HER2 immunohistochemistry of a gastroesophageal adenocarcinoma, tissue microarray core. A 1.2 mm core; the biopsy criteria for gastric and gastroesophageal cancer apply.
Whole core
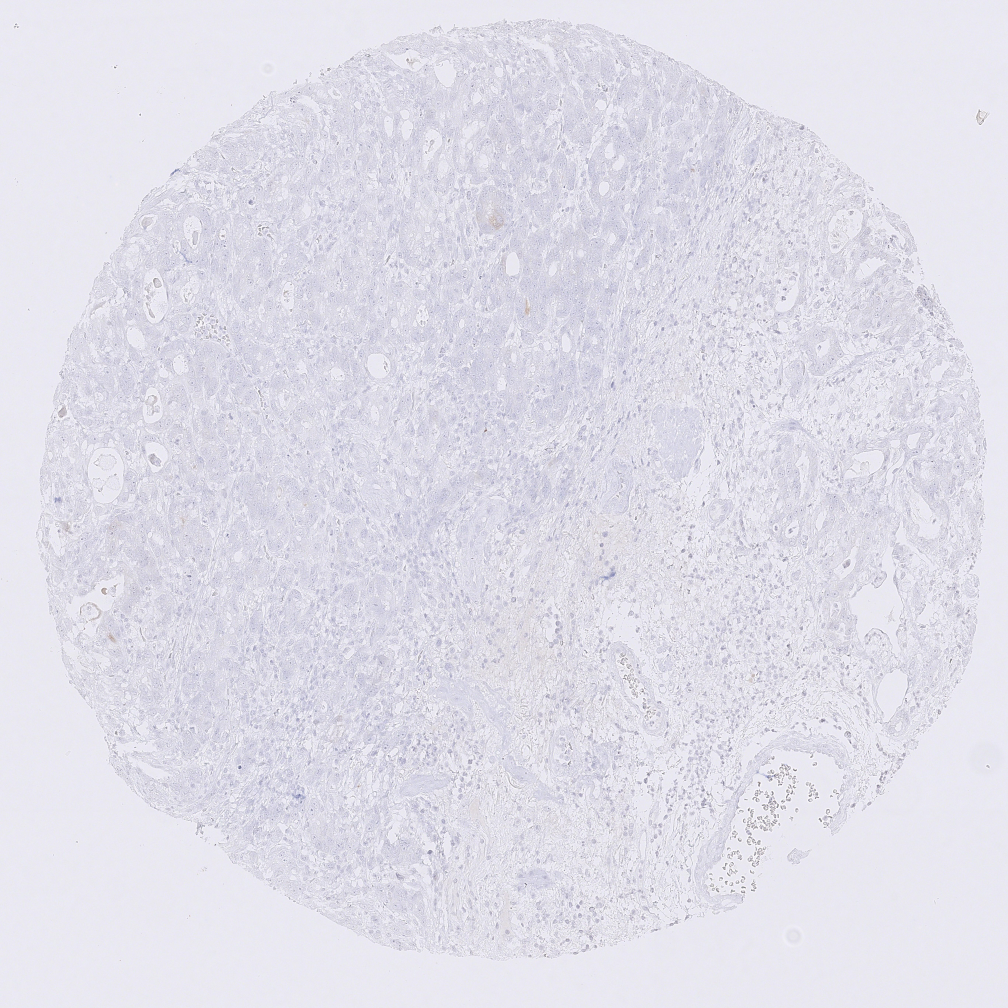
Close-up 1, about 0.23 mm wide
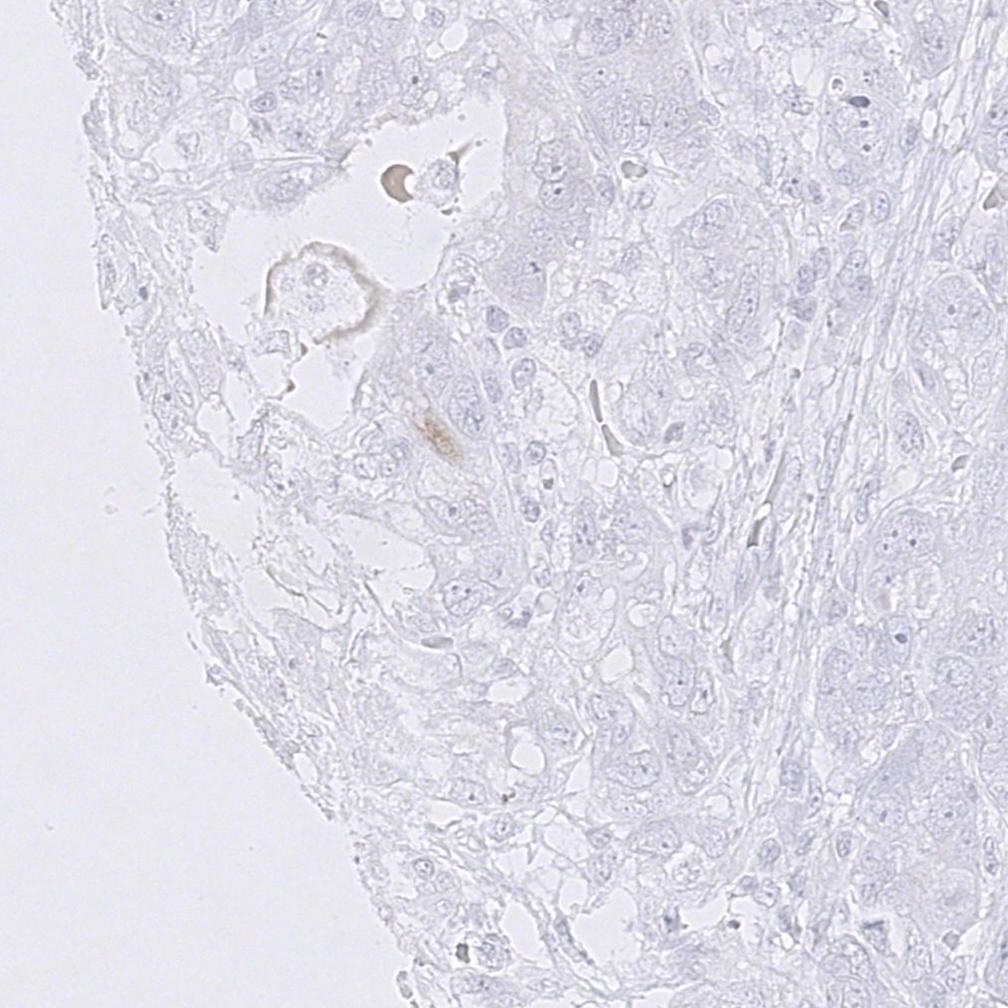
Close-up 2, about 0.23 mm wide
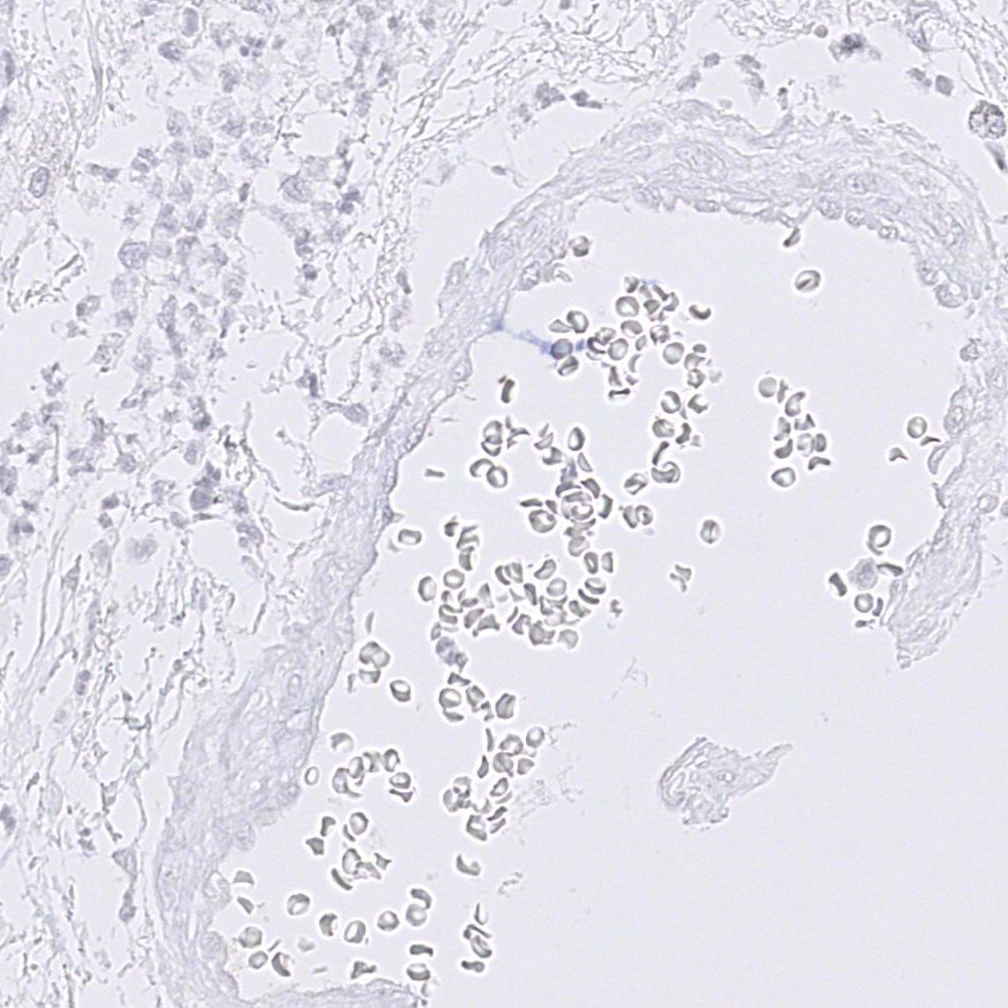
HER2 score: 0
Interpretation: negative